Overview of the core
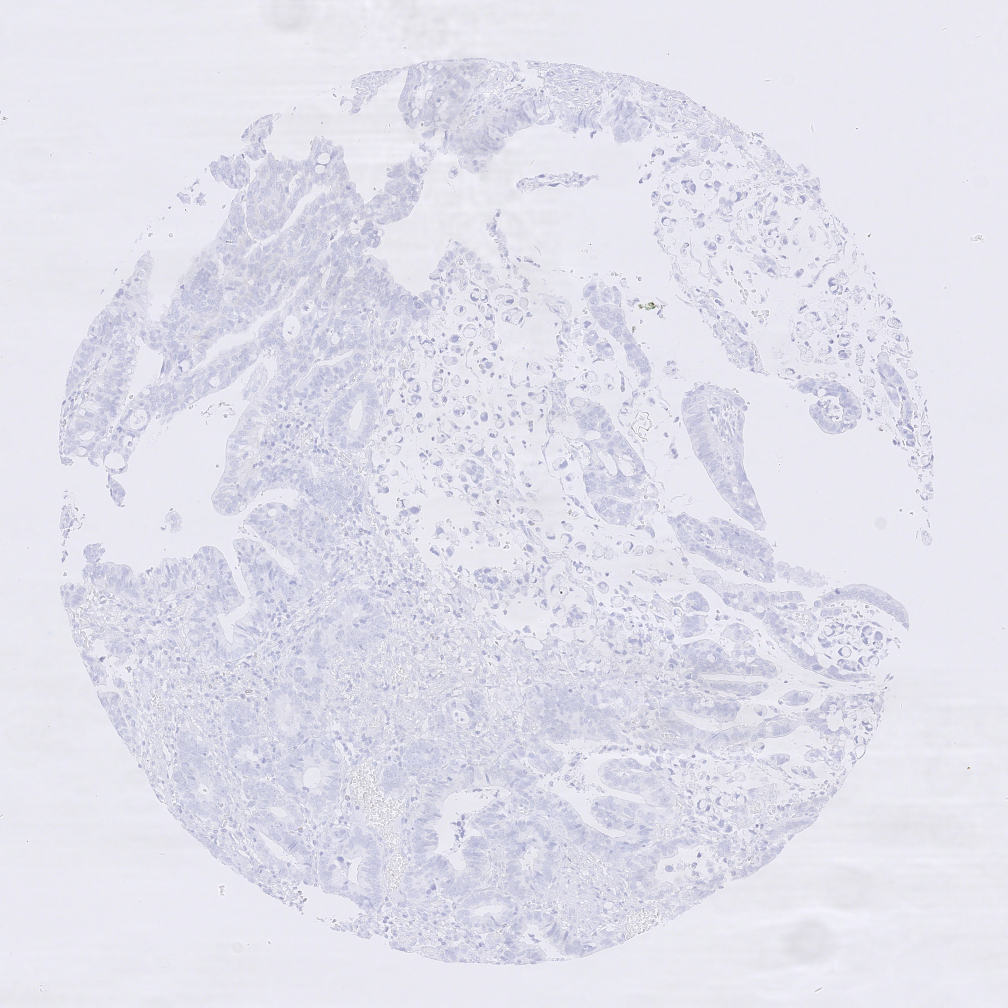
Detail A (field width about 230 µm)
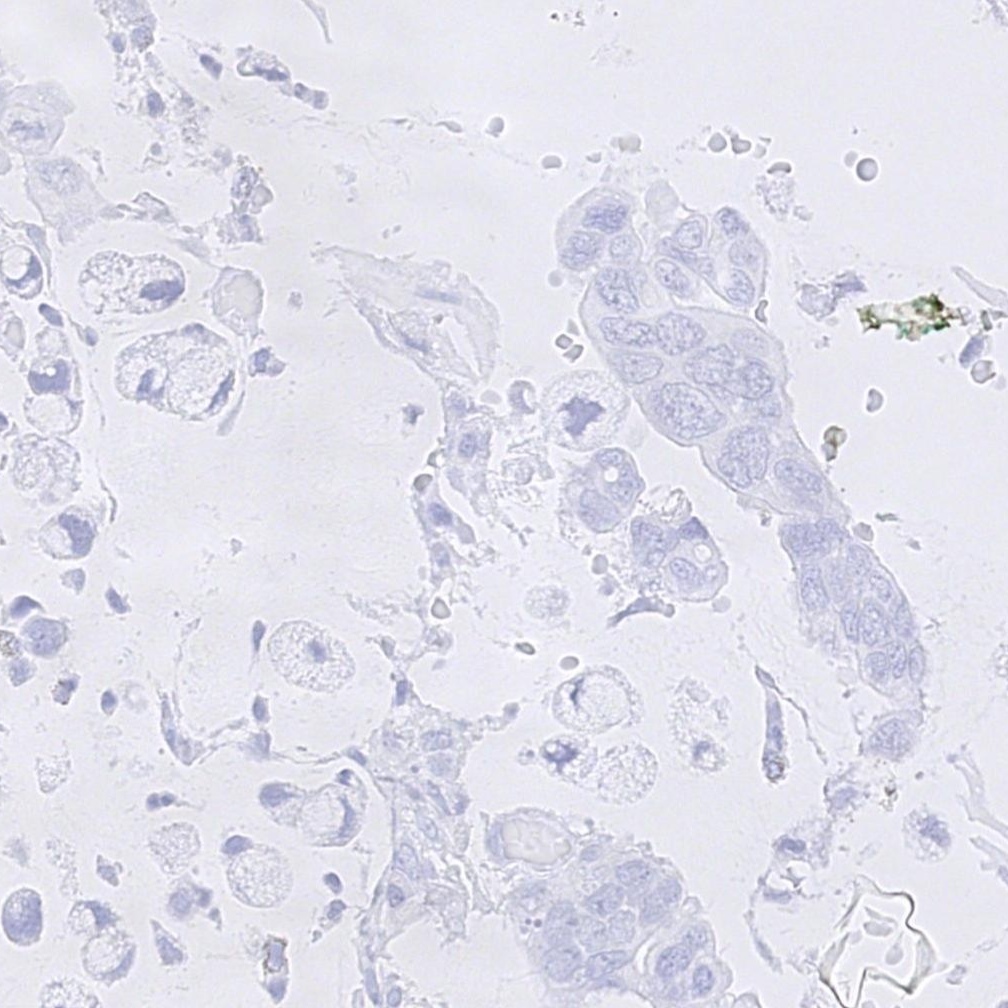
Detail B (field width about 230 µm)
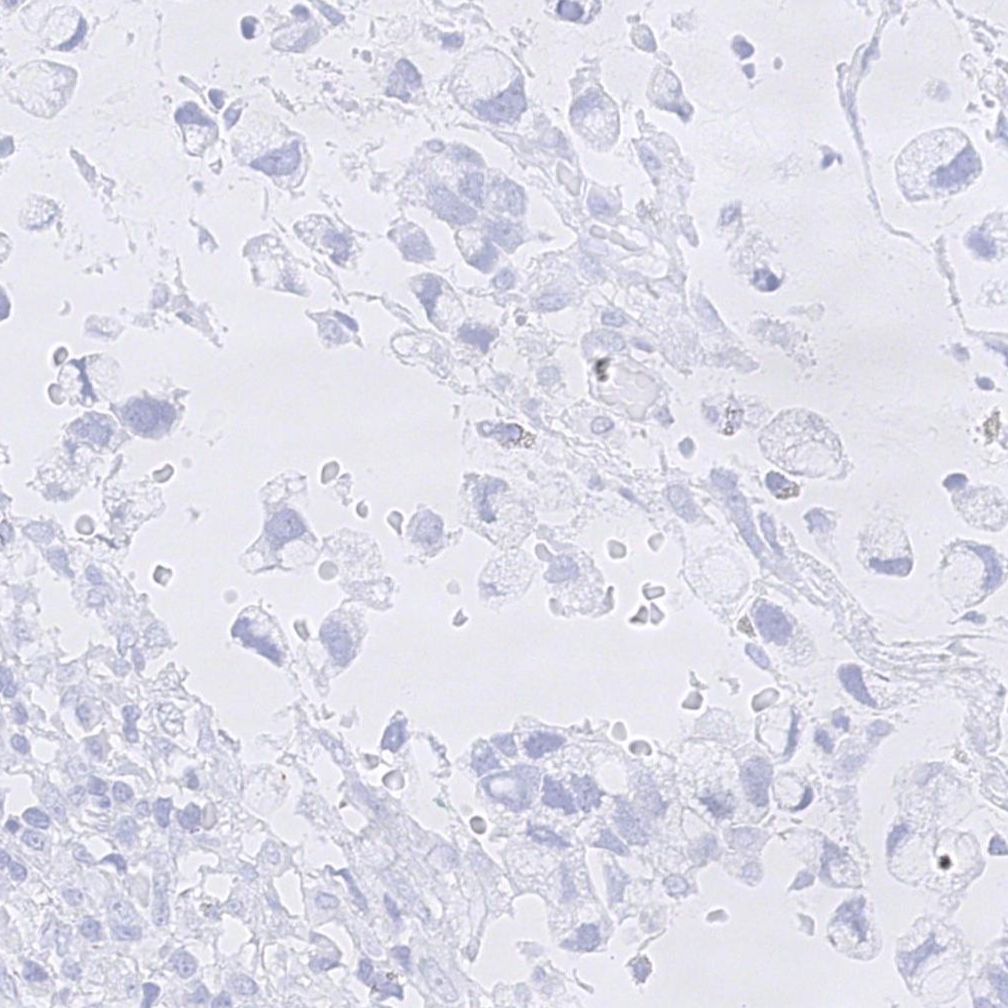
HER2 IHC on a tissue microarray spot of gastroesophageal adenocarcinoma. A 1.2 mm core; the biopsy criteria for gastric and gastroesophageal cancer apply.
HER2 score 0, negative.